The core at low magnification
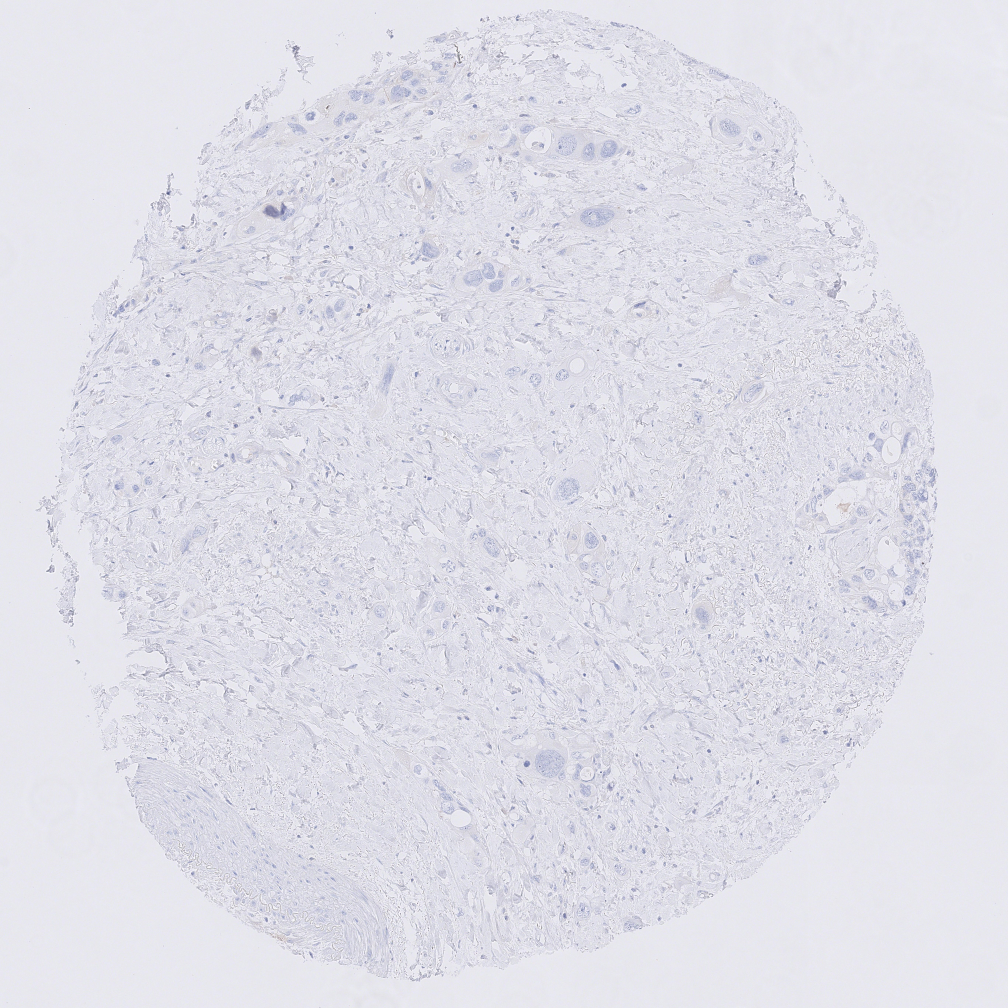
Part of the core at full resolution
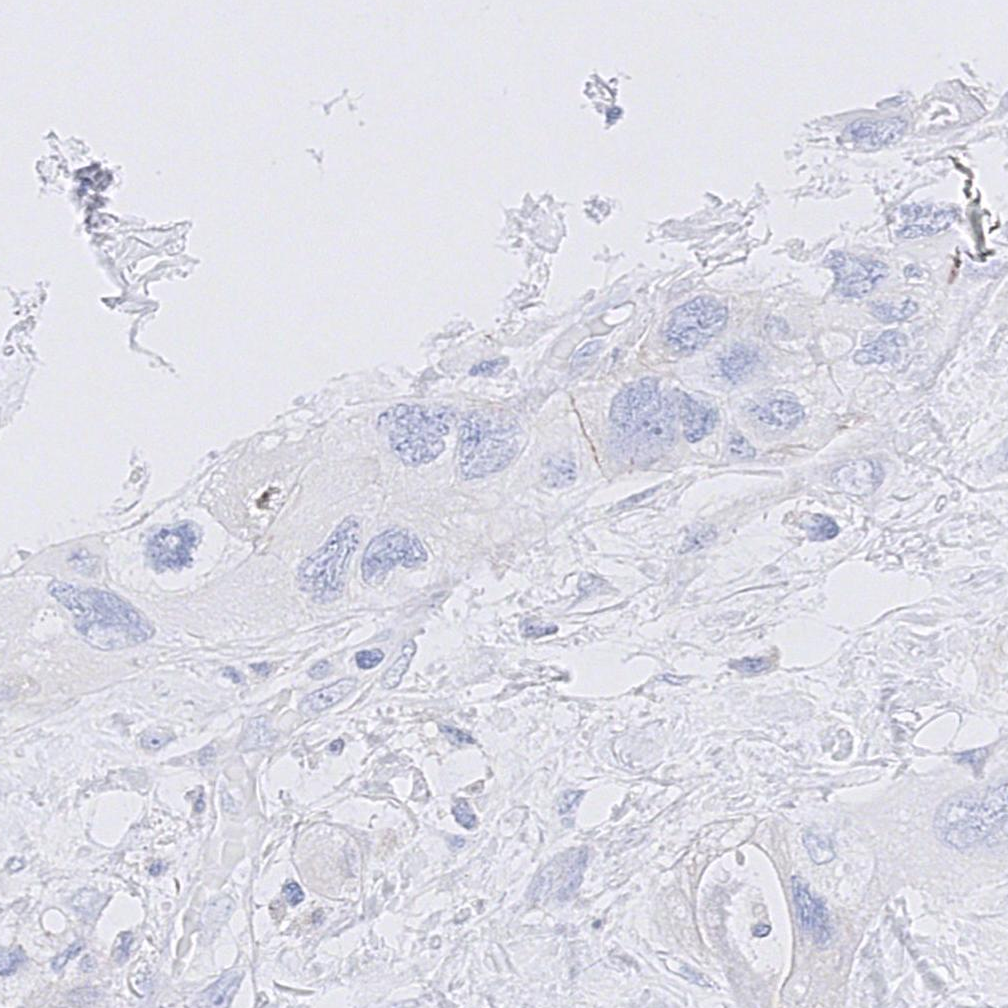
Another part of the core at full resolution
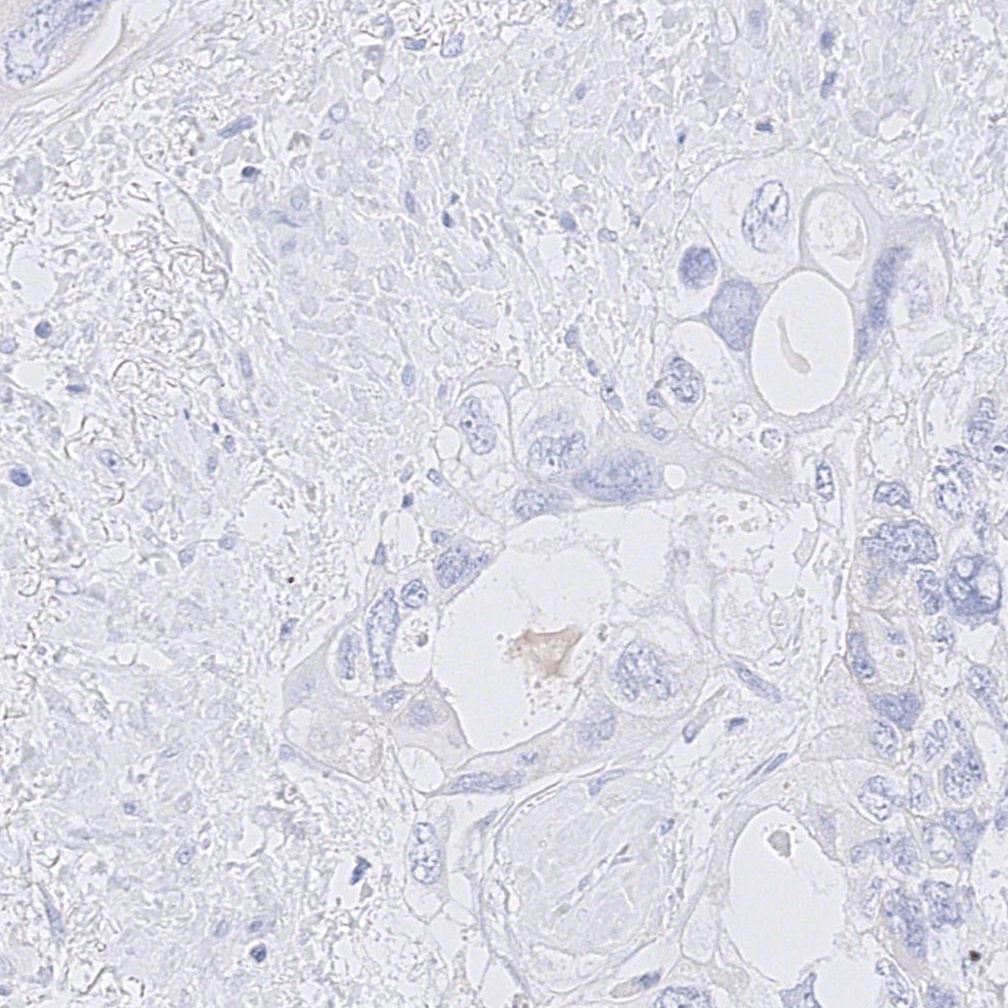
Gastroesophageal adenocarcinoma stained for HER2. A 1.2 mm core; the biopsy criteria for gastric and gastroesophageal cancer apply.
This core's HER2 status is negative.